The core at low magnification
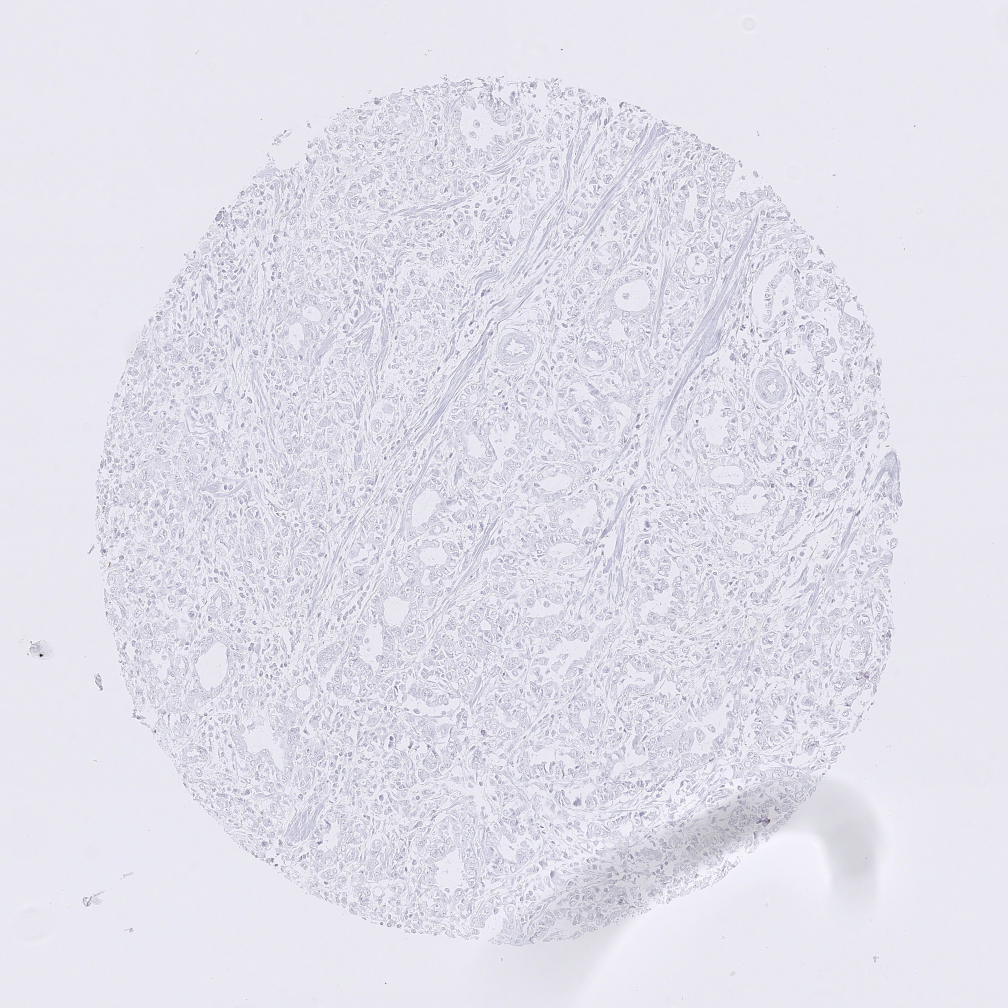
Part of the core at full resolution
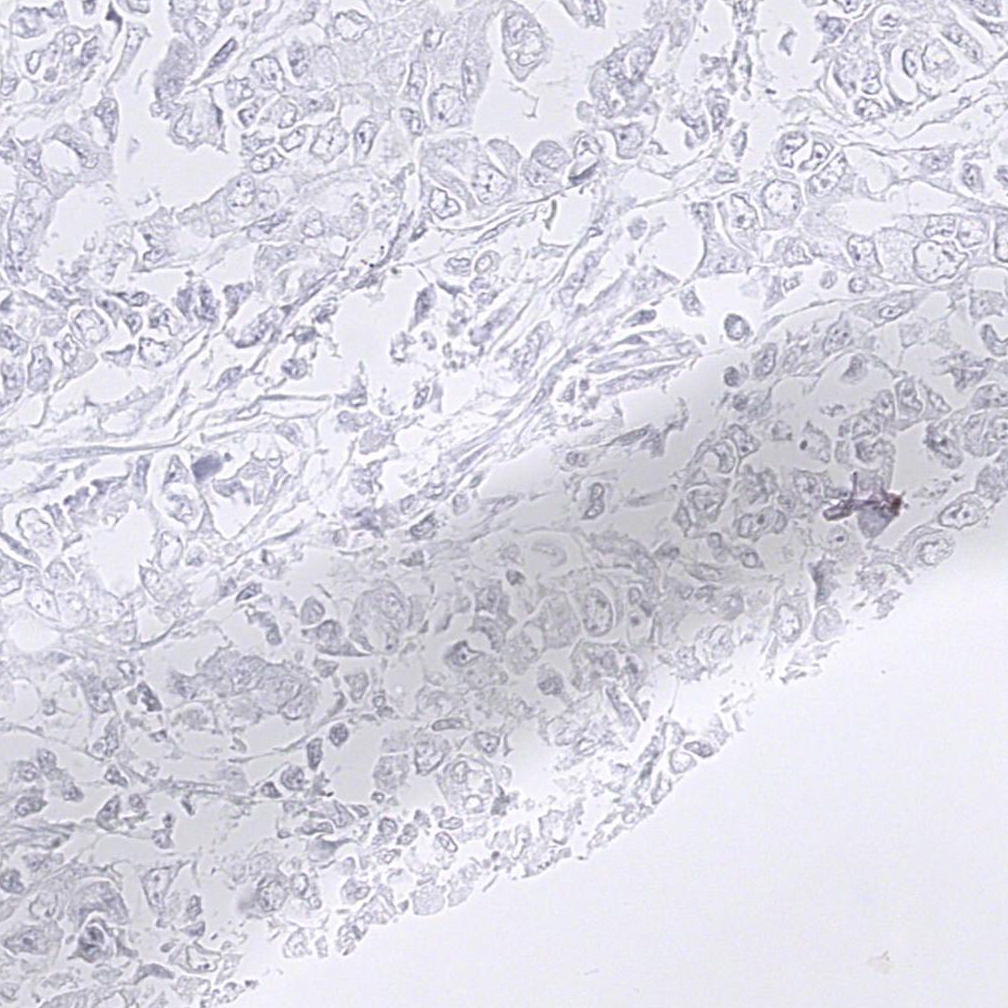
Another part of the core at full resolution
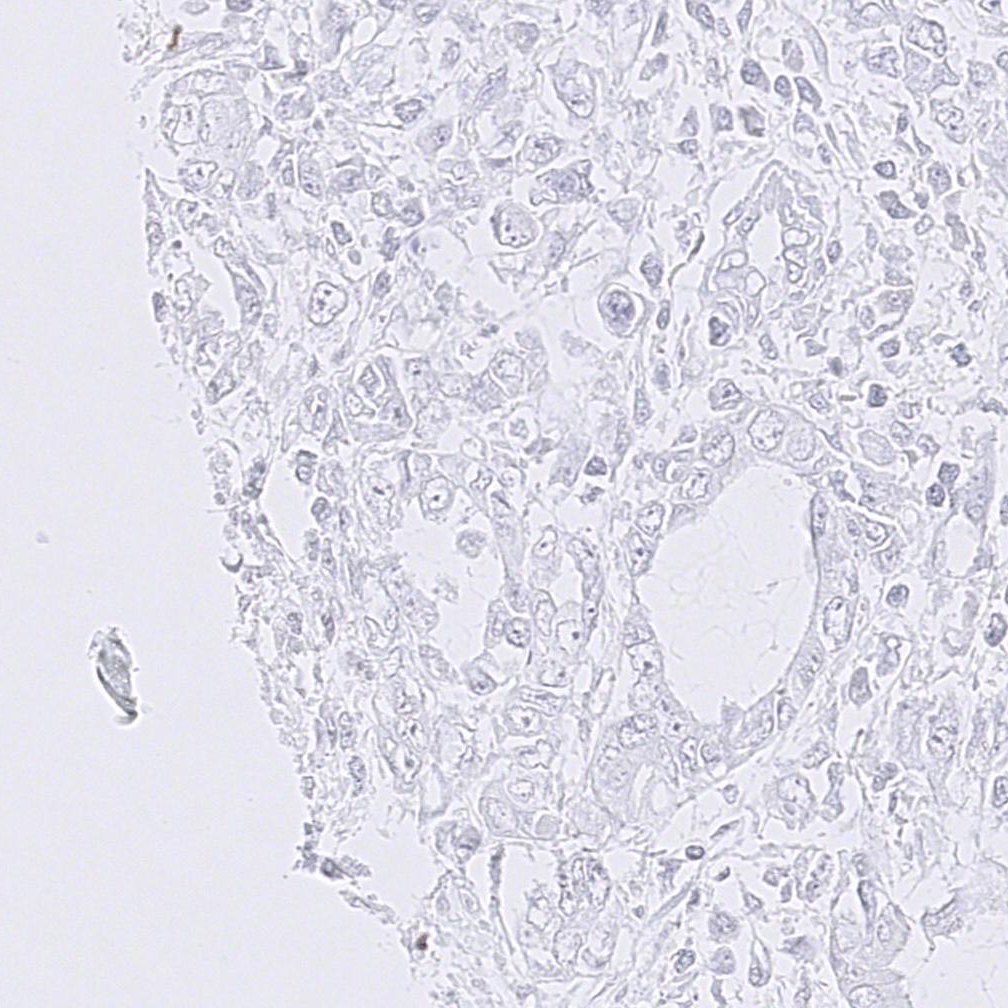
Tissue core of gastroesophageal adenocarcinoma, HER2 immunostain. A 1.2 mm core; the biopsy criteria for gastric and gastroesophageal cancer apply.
{"her2_ihc_score": "0", "interpretation": "negative"}